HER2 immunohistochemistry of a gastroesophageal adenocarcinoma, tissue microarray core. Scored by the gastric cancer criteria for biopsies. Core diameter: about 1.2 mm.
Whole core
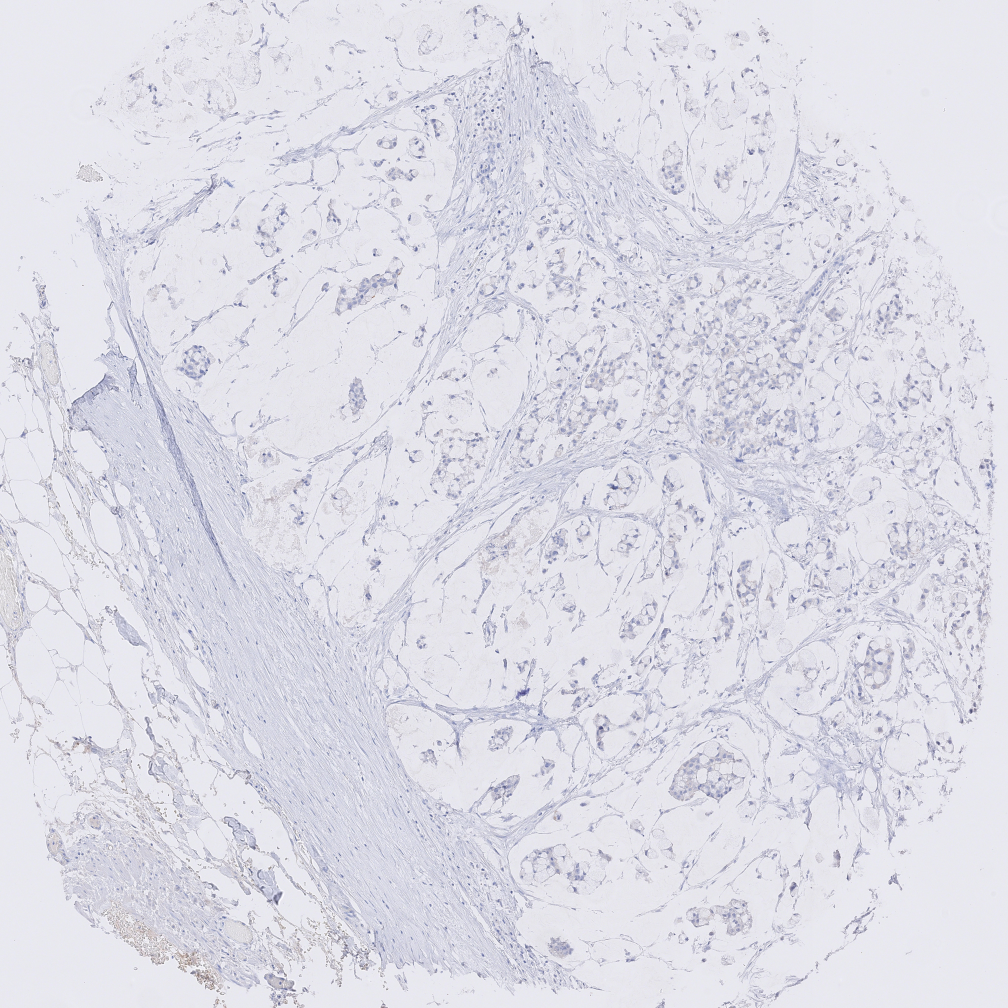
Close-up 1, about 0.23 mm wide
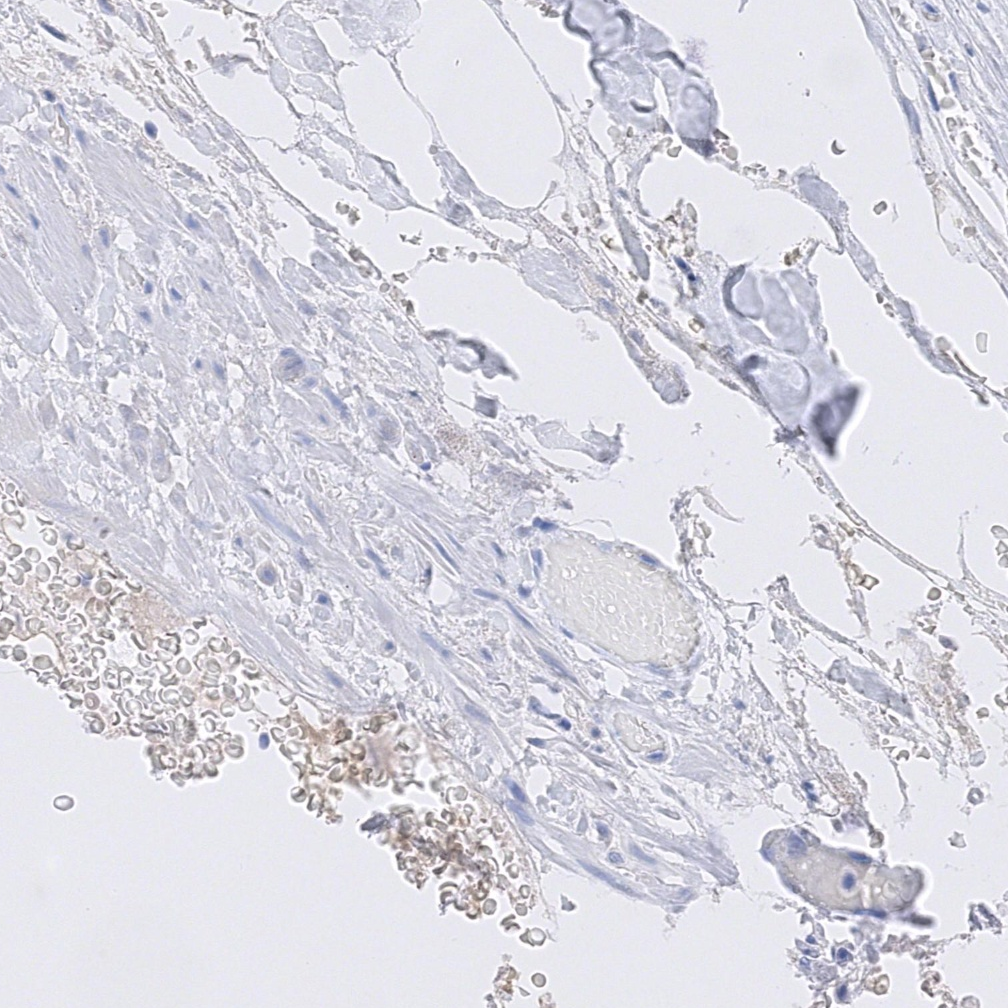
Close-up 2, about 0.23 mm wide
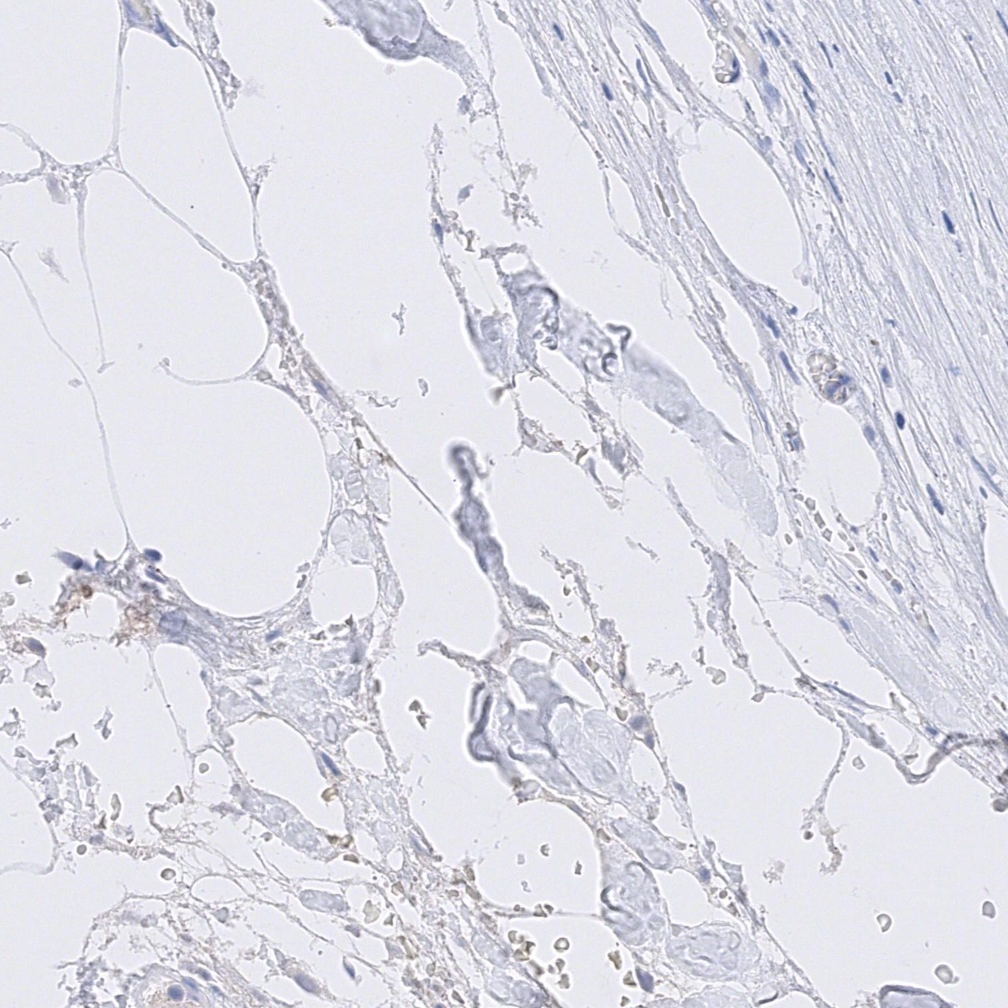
HER2 status: negative